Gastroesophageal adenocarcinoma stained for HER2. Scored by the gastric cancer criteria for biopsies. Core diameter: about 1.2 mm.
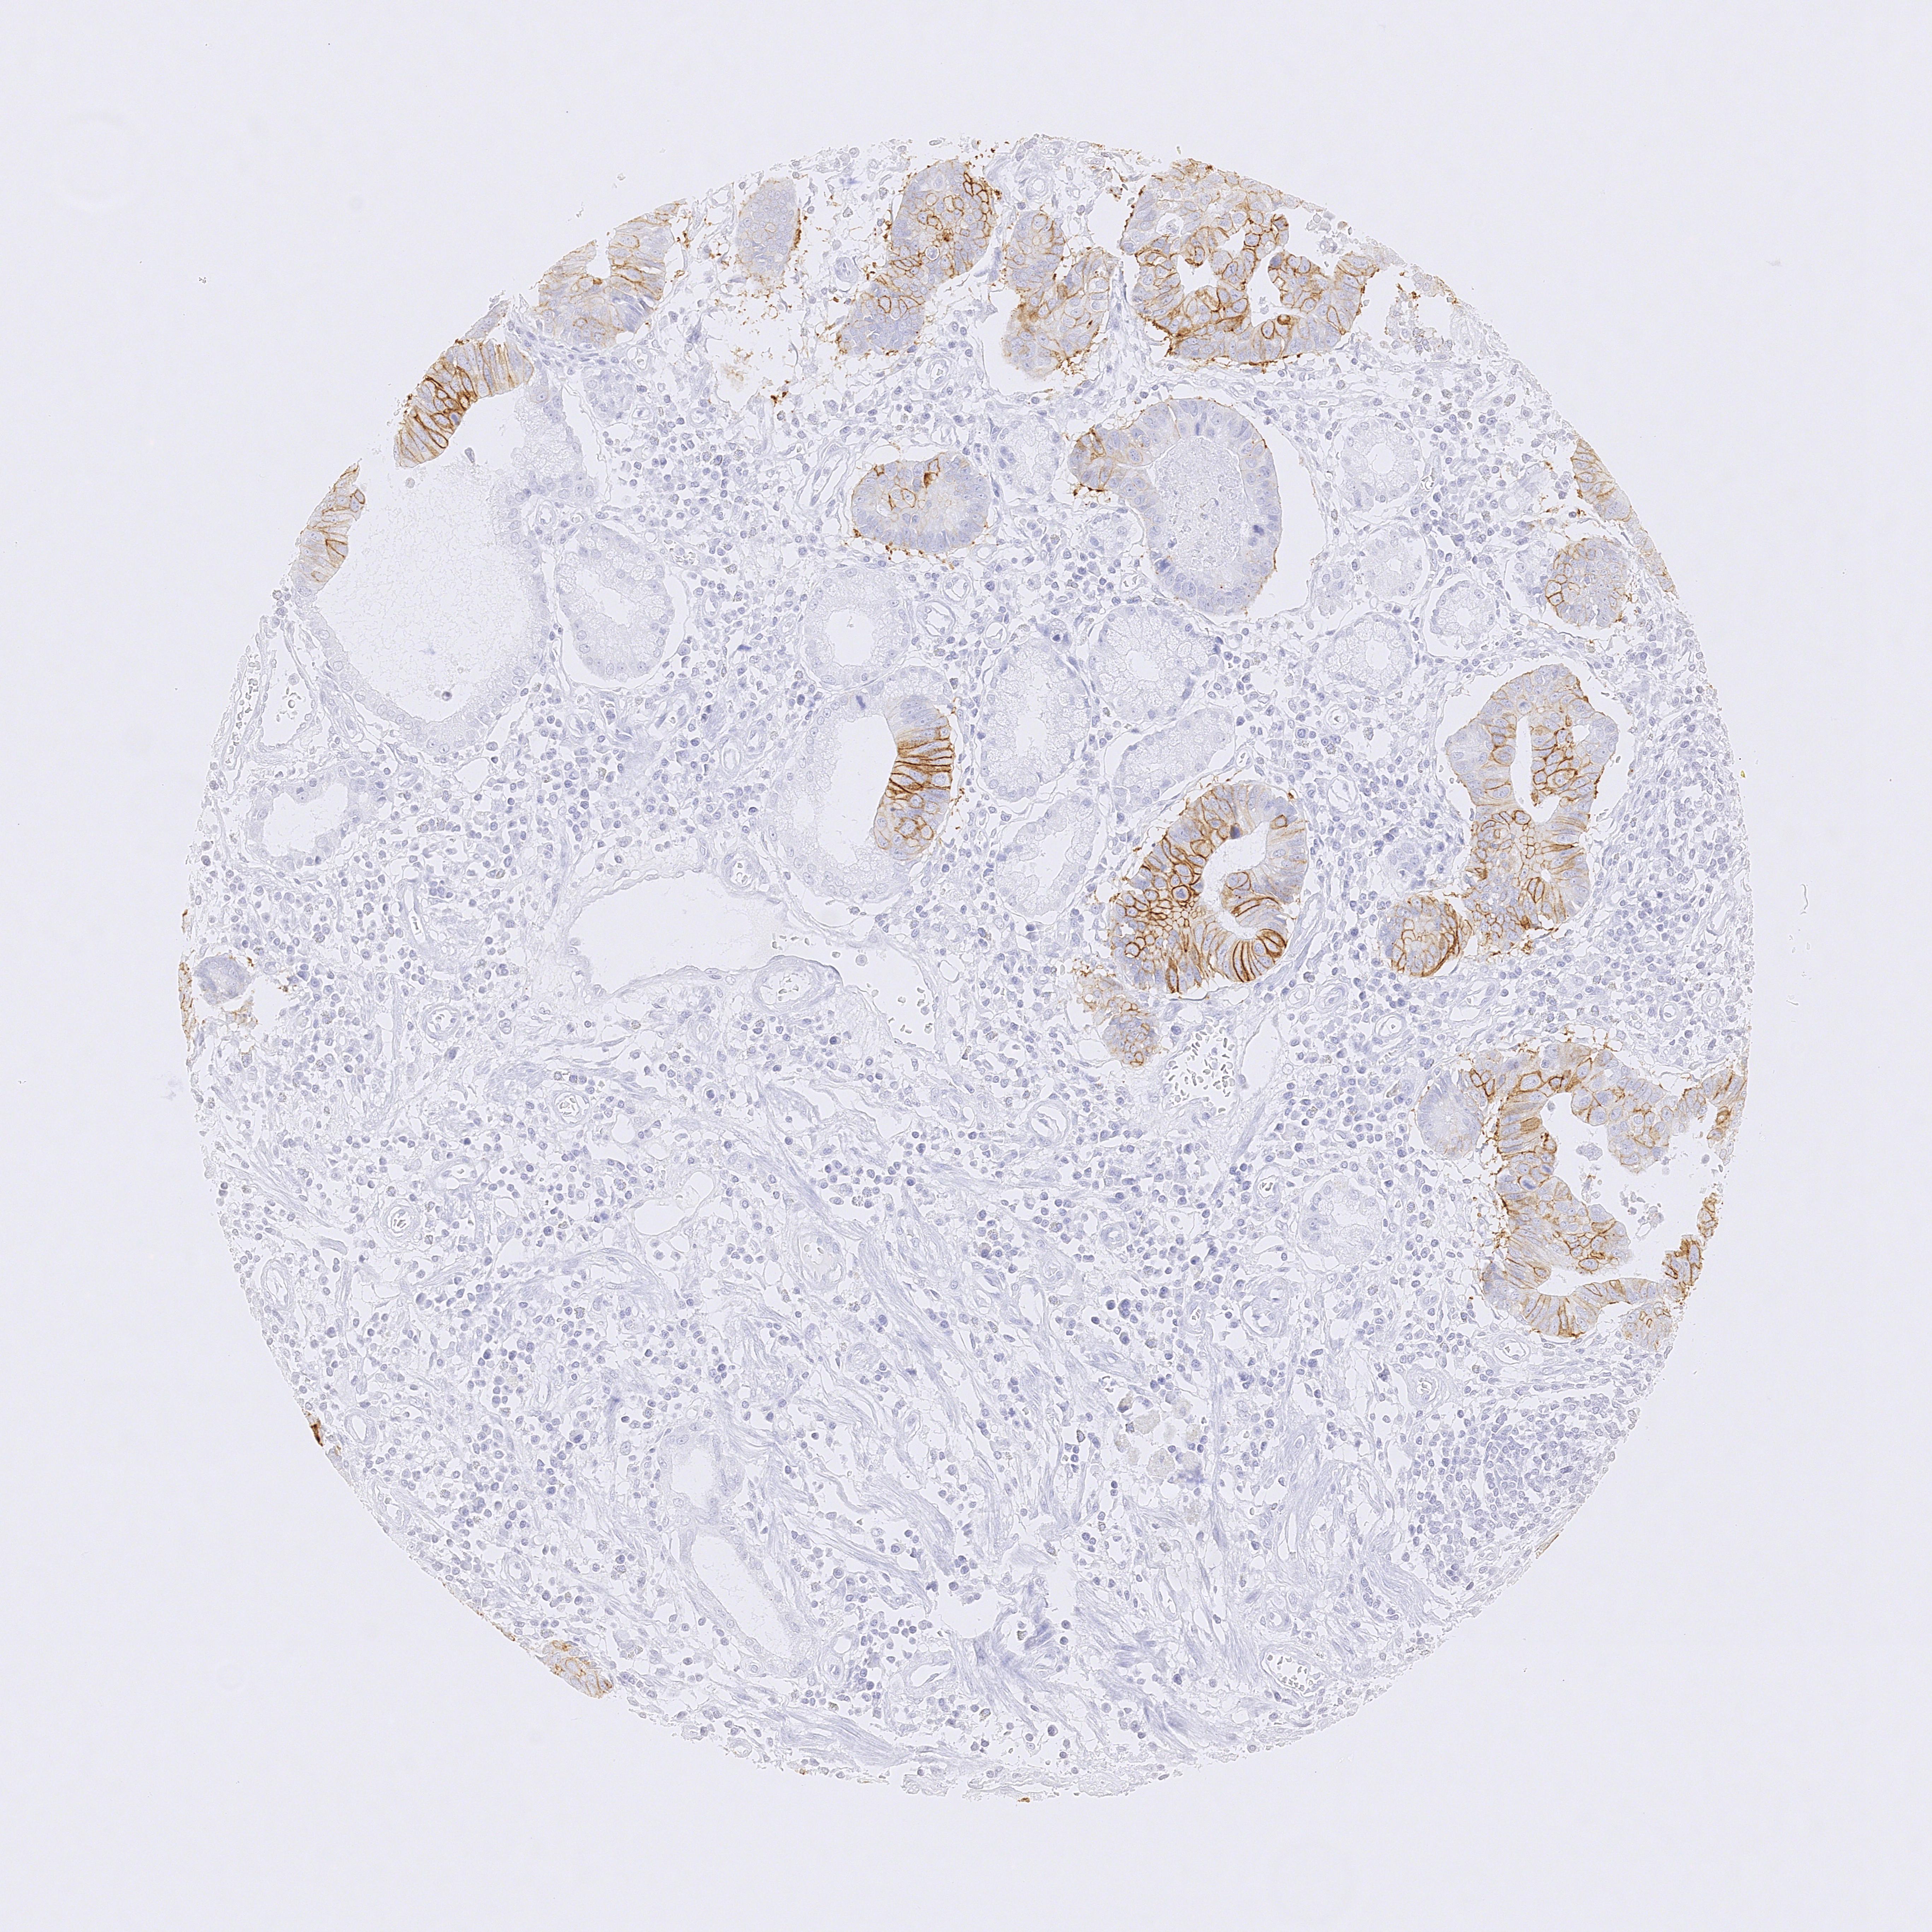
HER2 score: 3+
Interpretation: positive